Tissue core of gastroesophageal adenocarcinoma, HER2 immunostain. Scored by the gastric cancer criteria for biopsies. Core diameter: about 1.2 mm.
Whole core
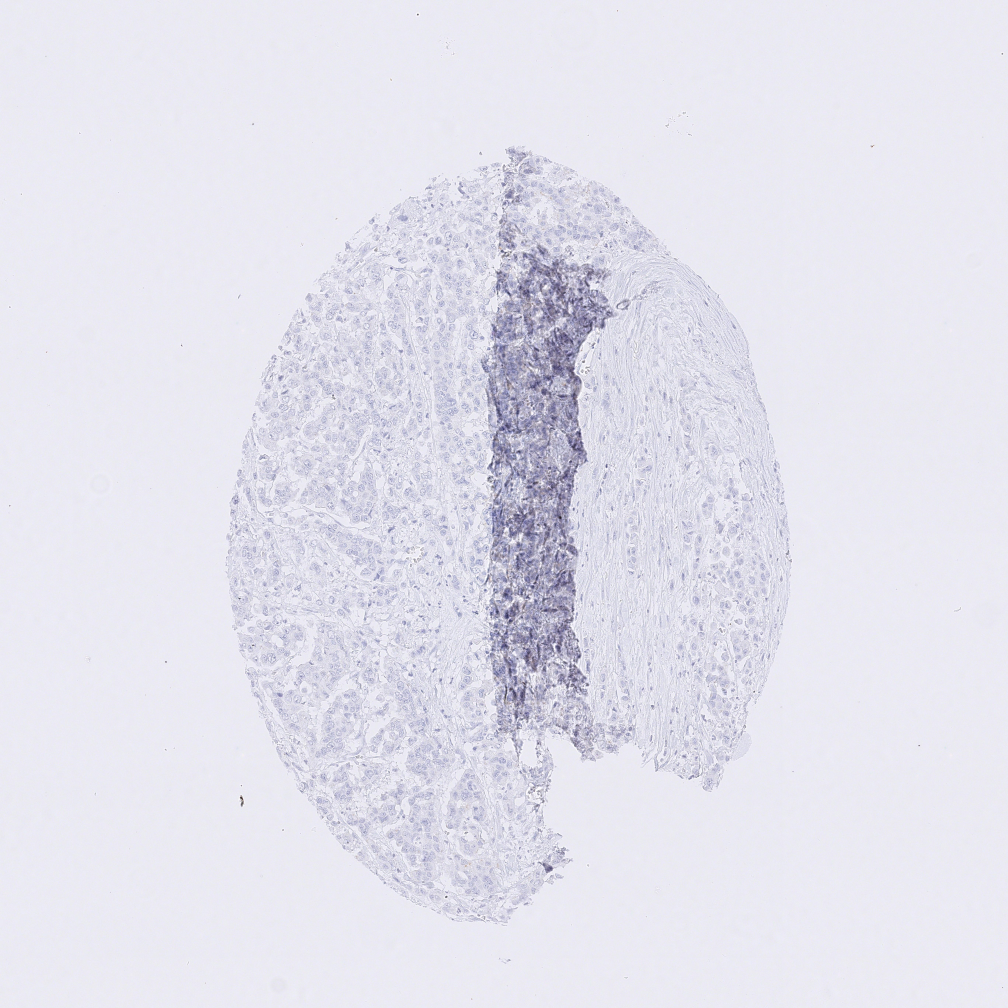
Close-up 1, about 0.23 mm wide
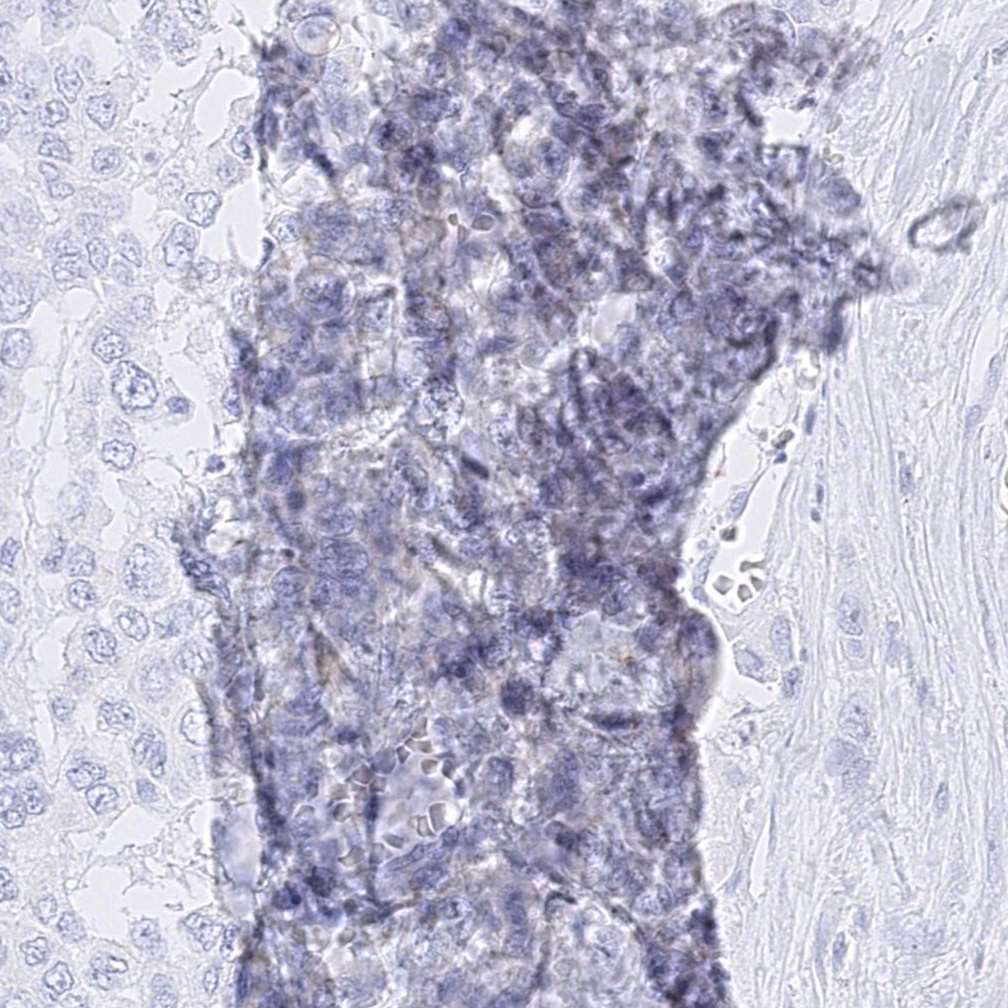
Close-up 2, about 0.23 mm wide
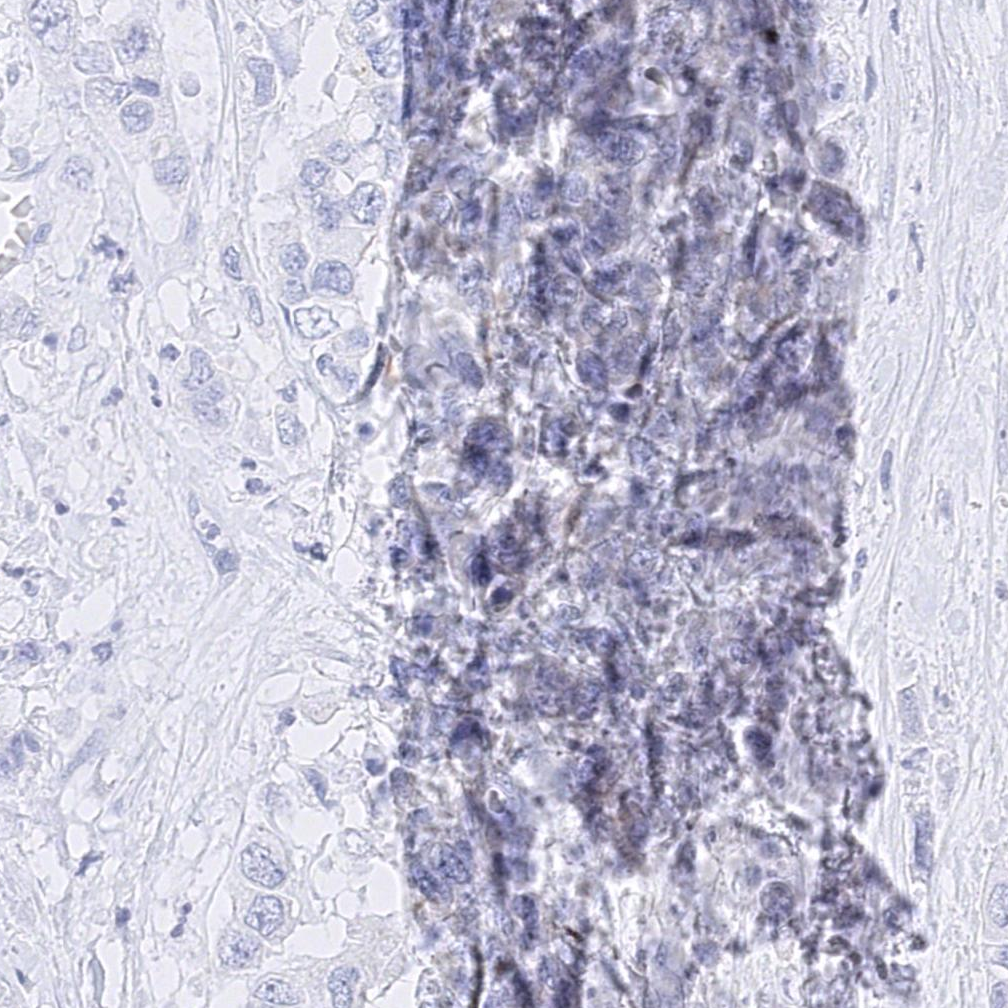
Negative for HER2 by immunohistochemistry (score 0).